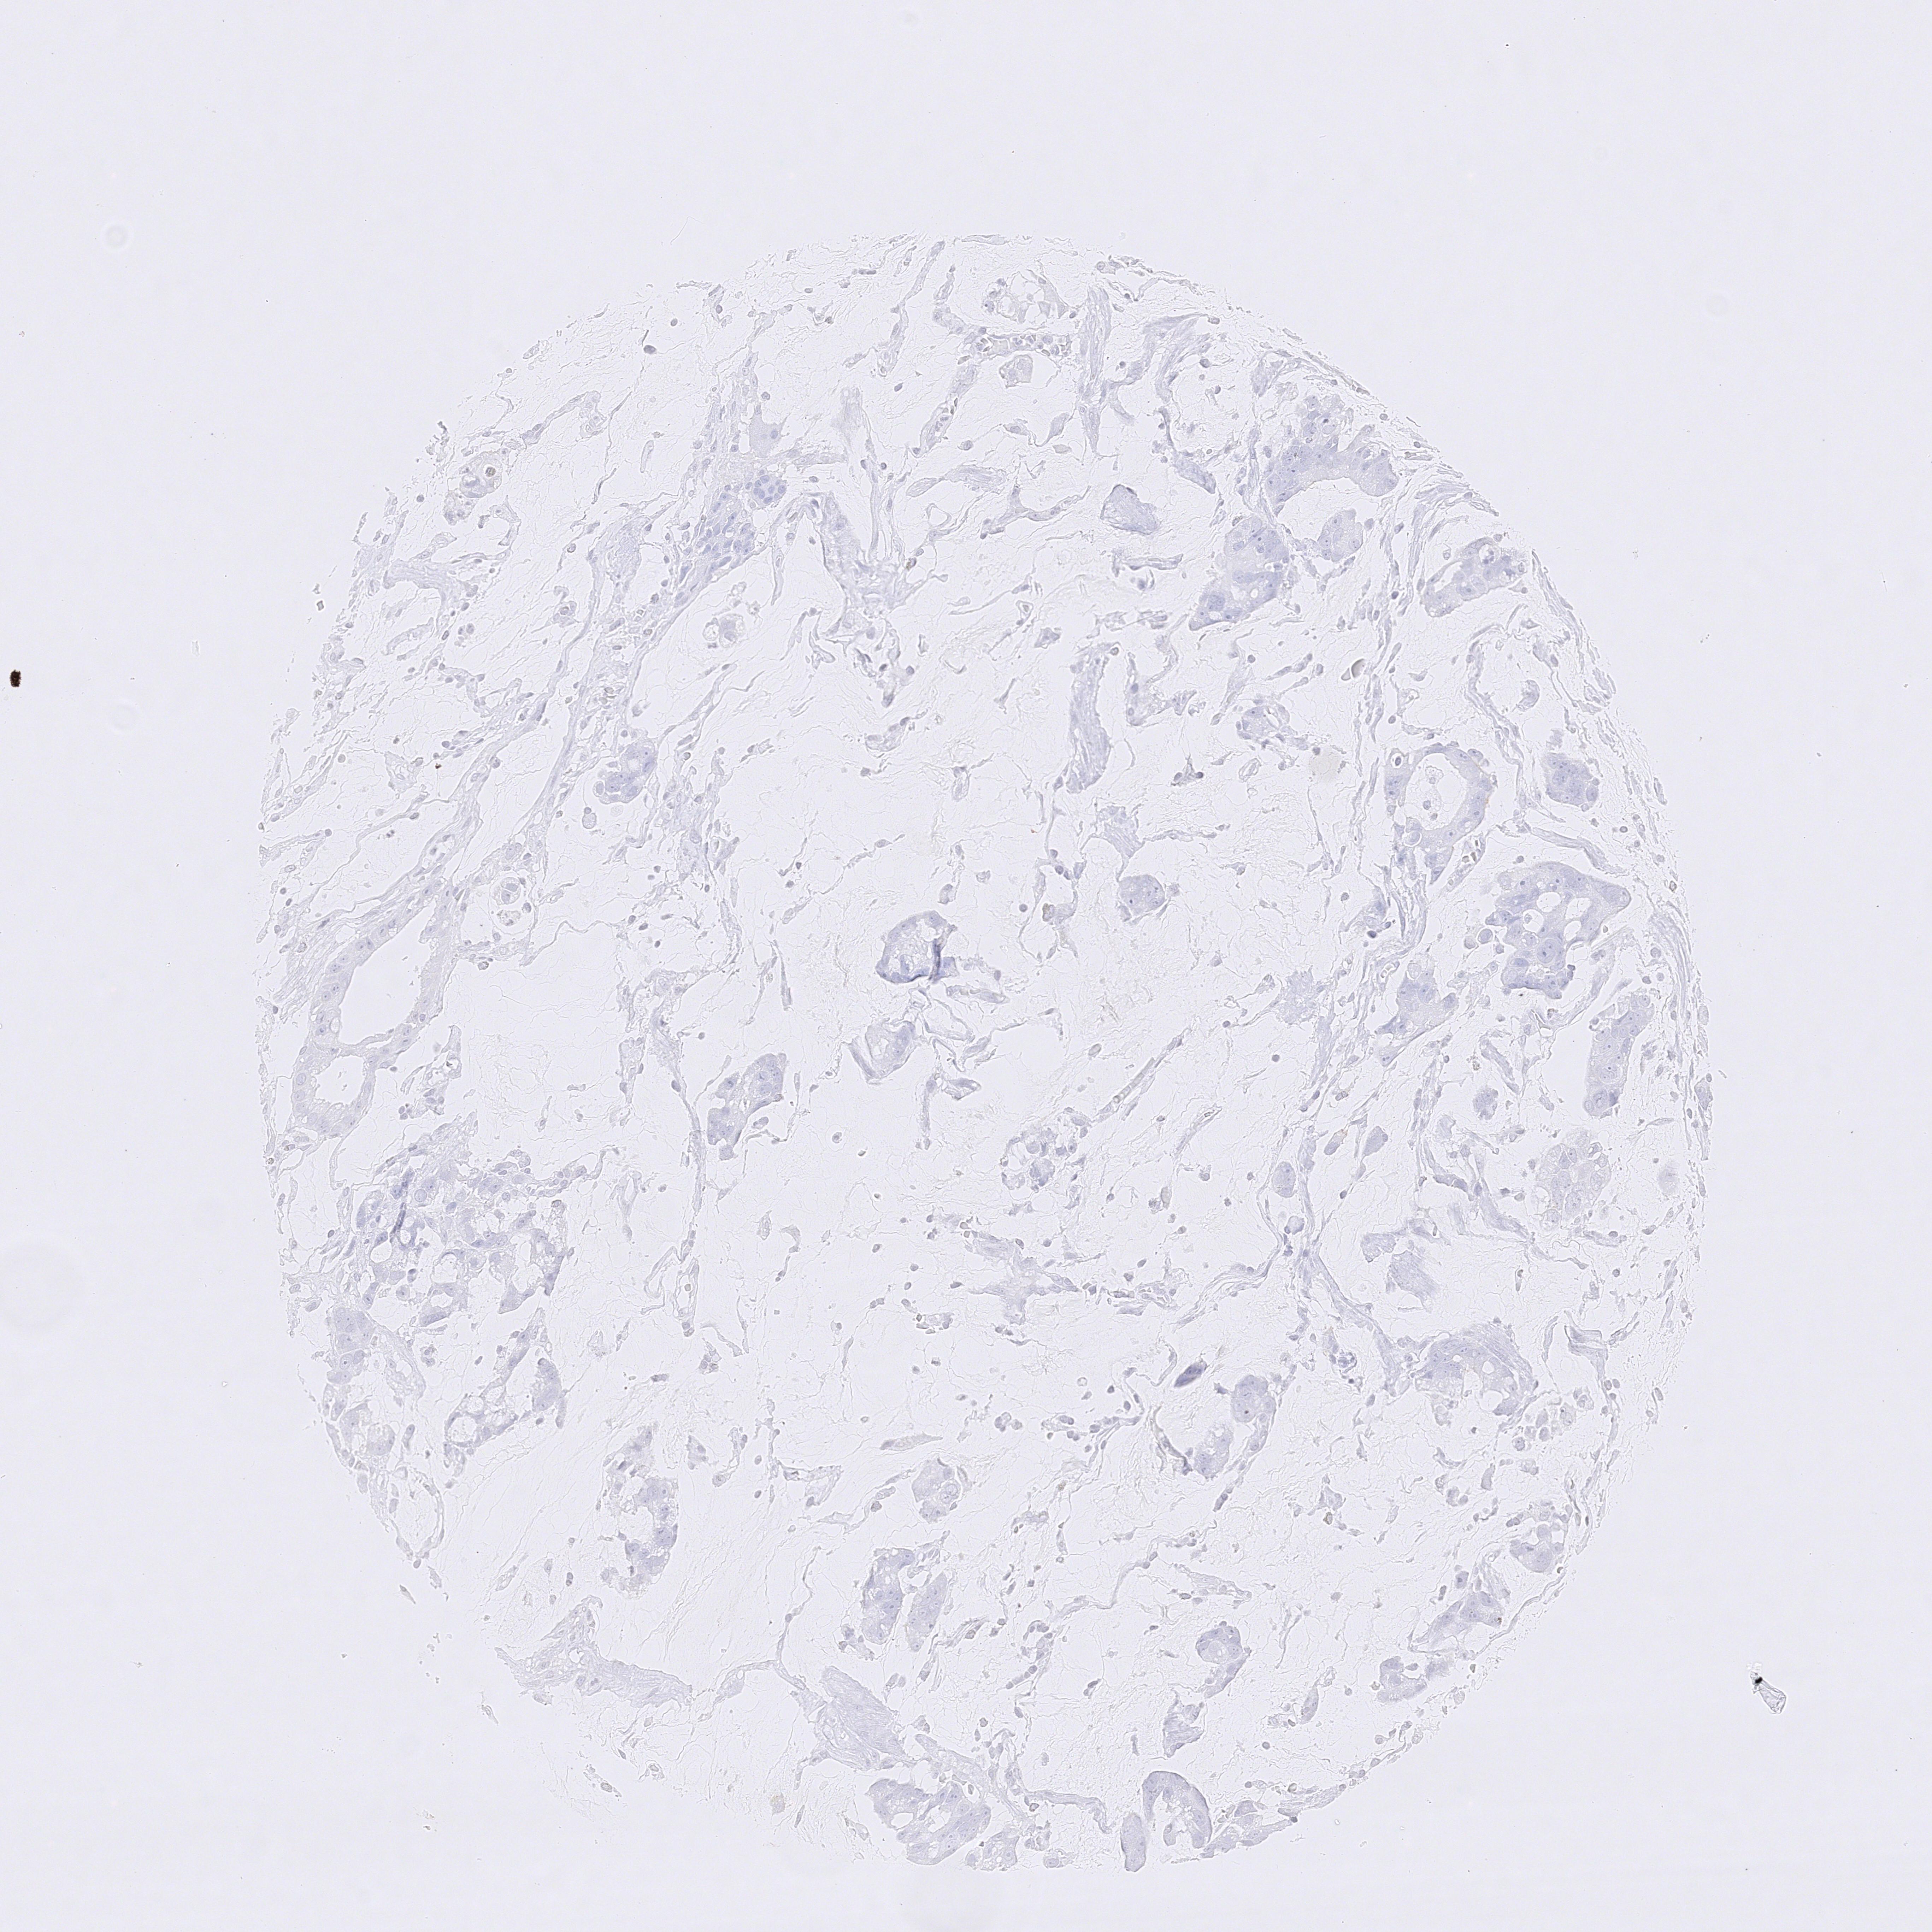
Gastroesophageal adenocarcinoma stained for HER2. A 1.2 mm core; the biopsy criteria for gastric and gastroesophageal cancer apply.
HER2 score: 0
Interpretation: negative